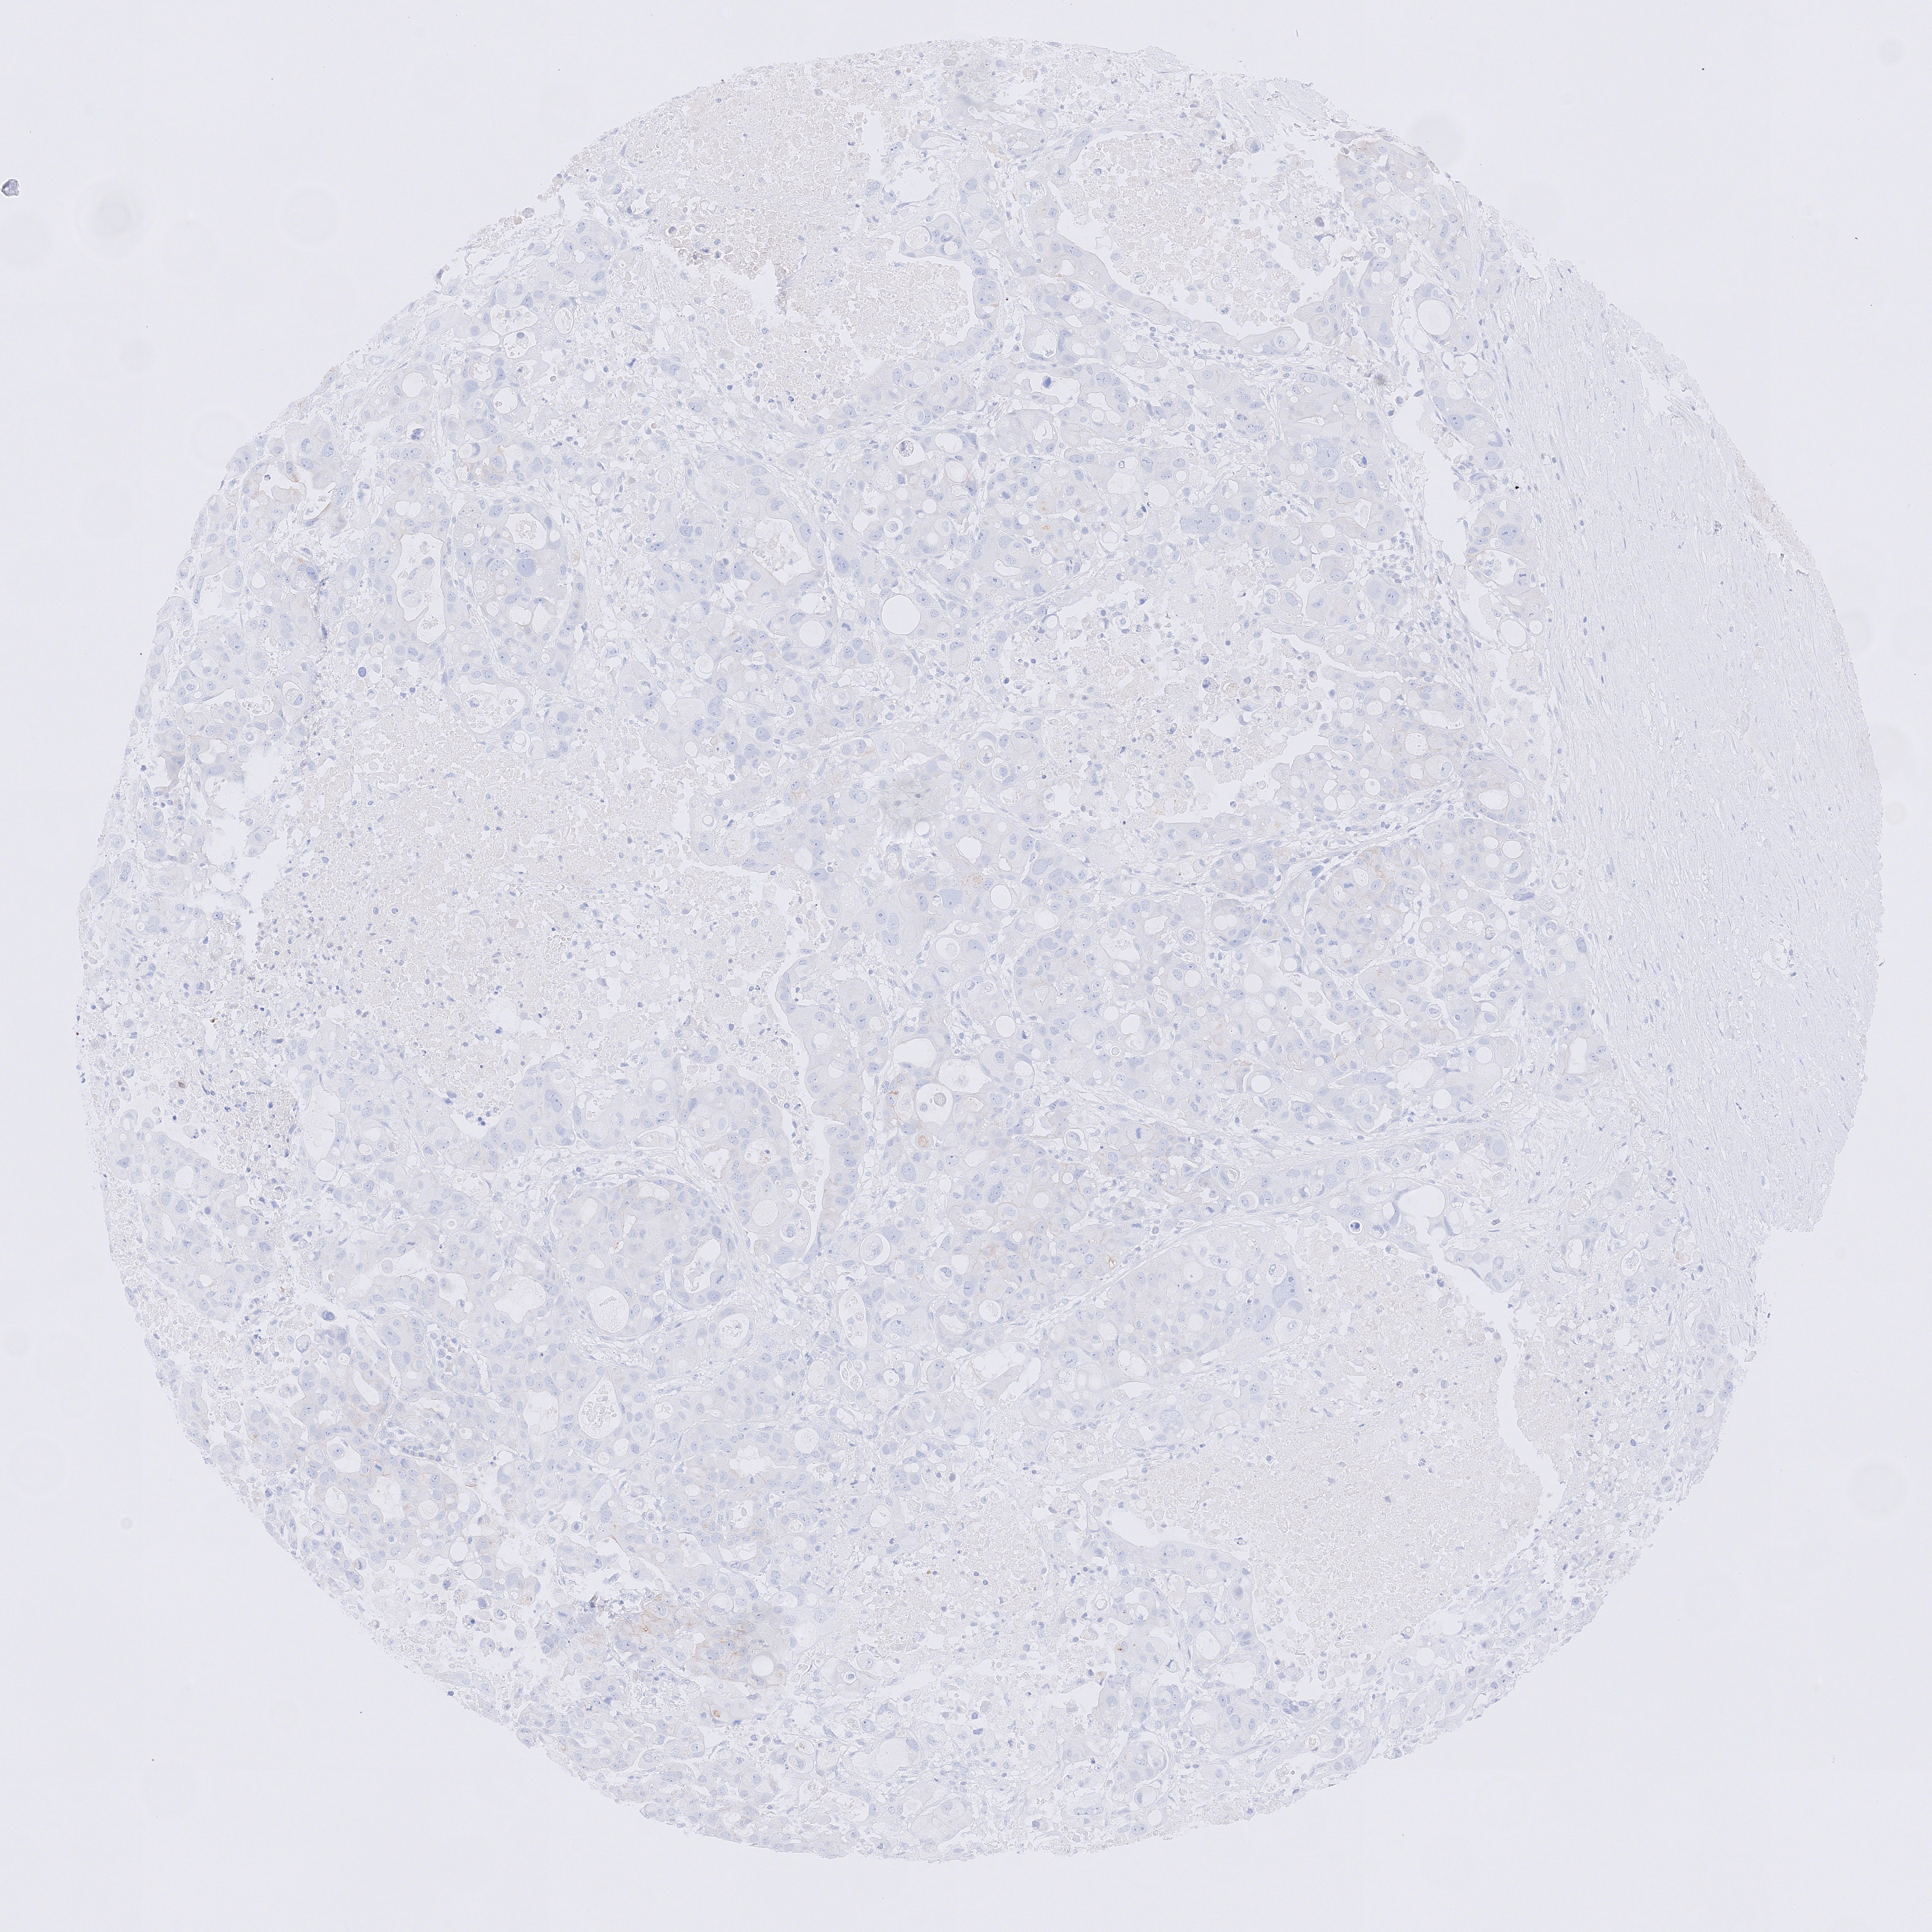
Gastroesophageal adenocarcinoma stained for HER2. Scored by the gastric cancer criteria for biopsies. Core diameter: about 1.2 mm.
HER2 status: negative